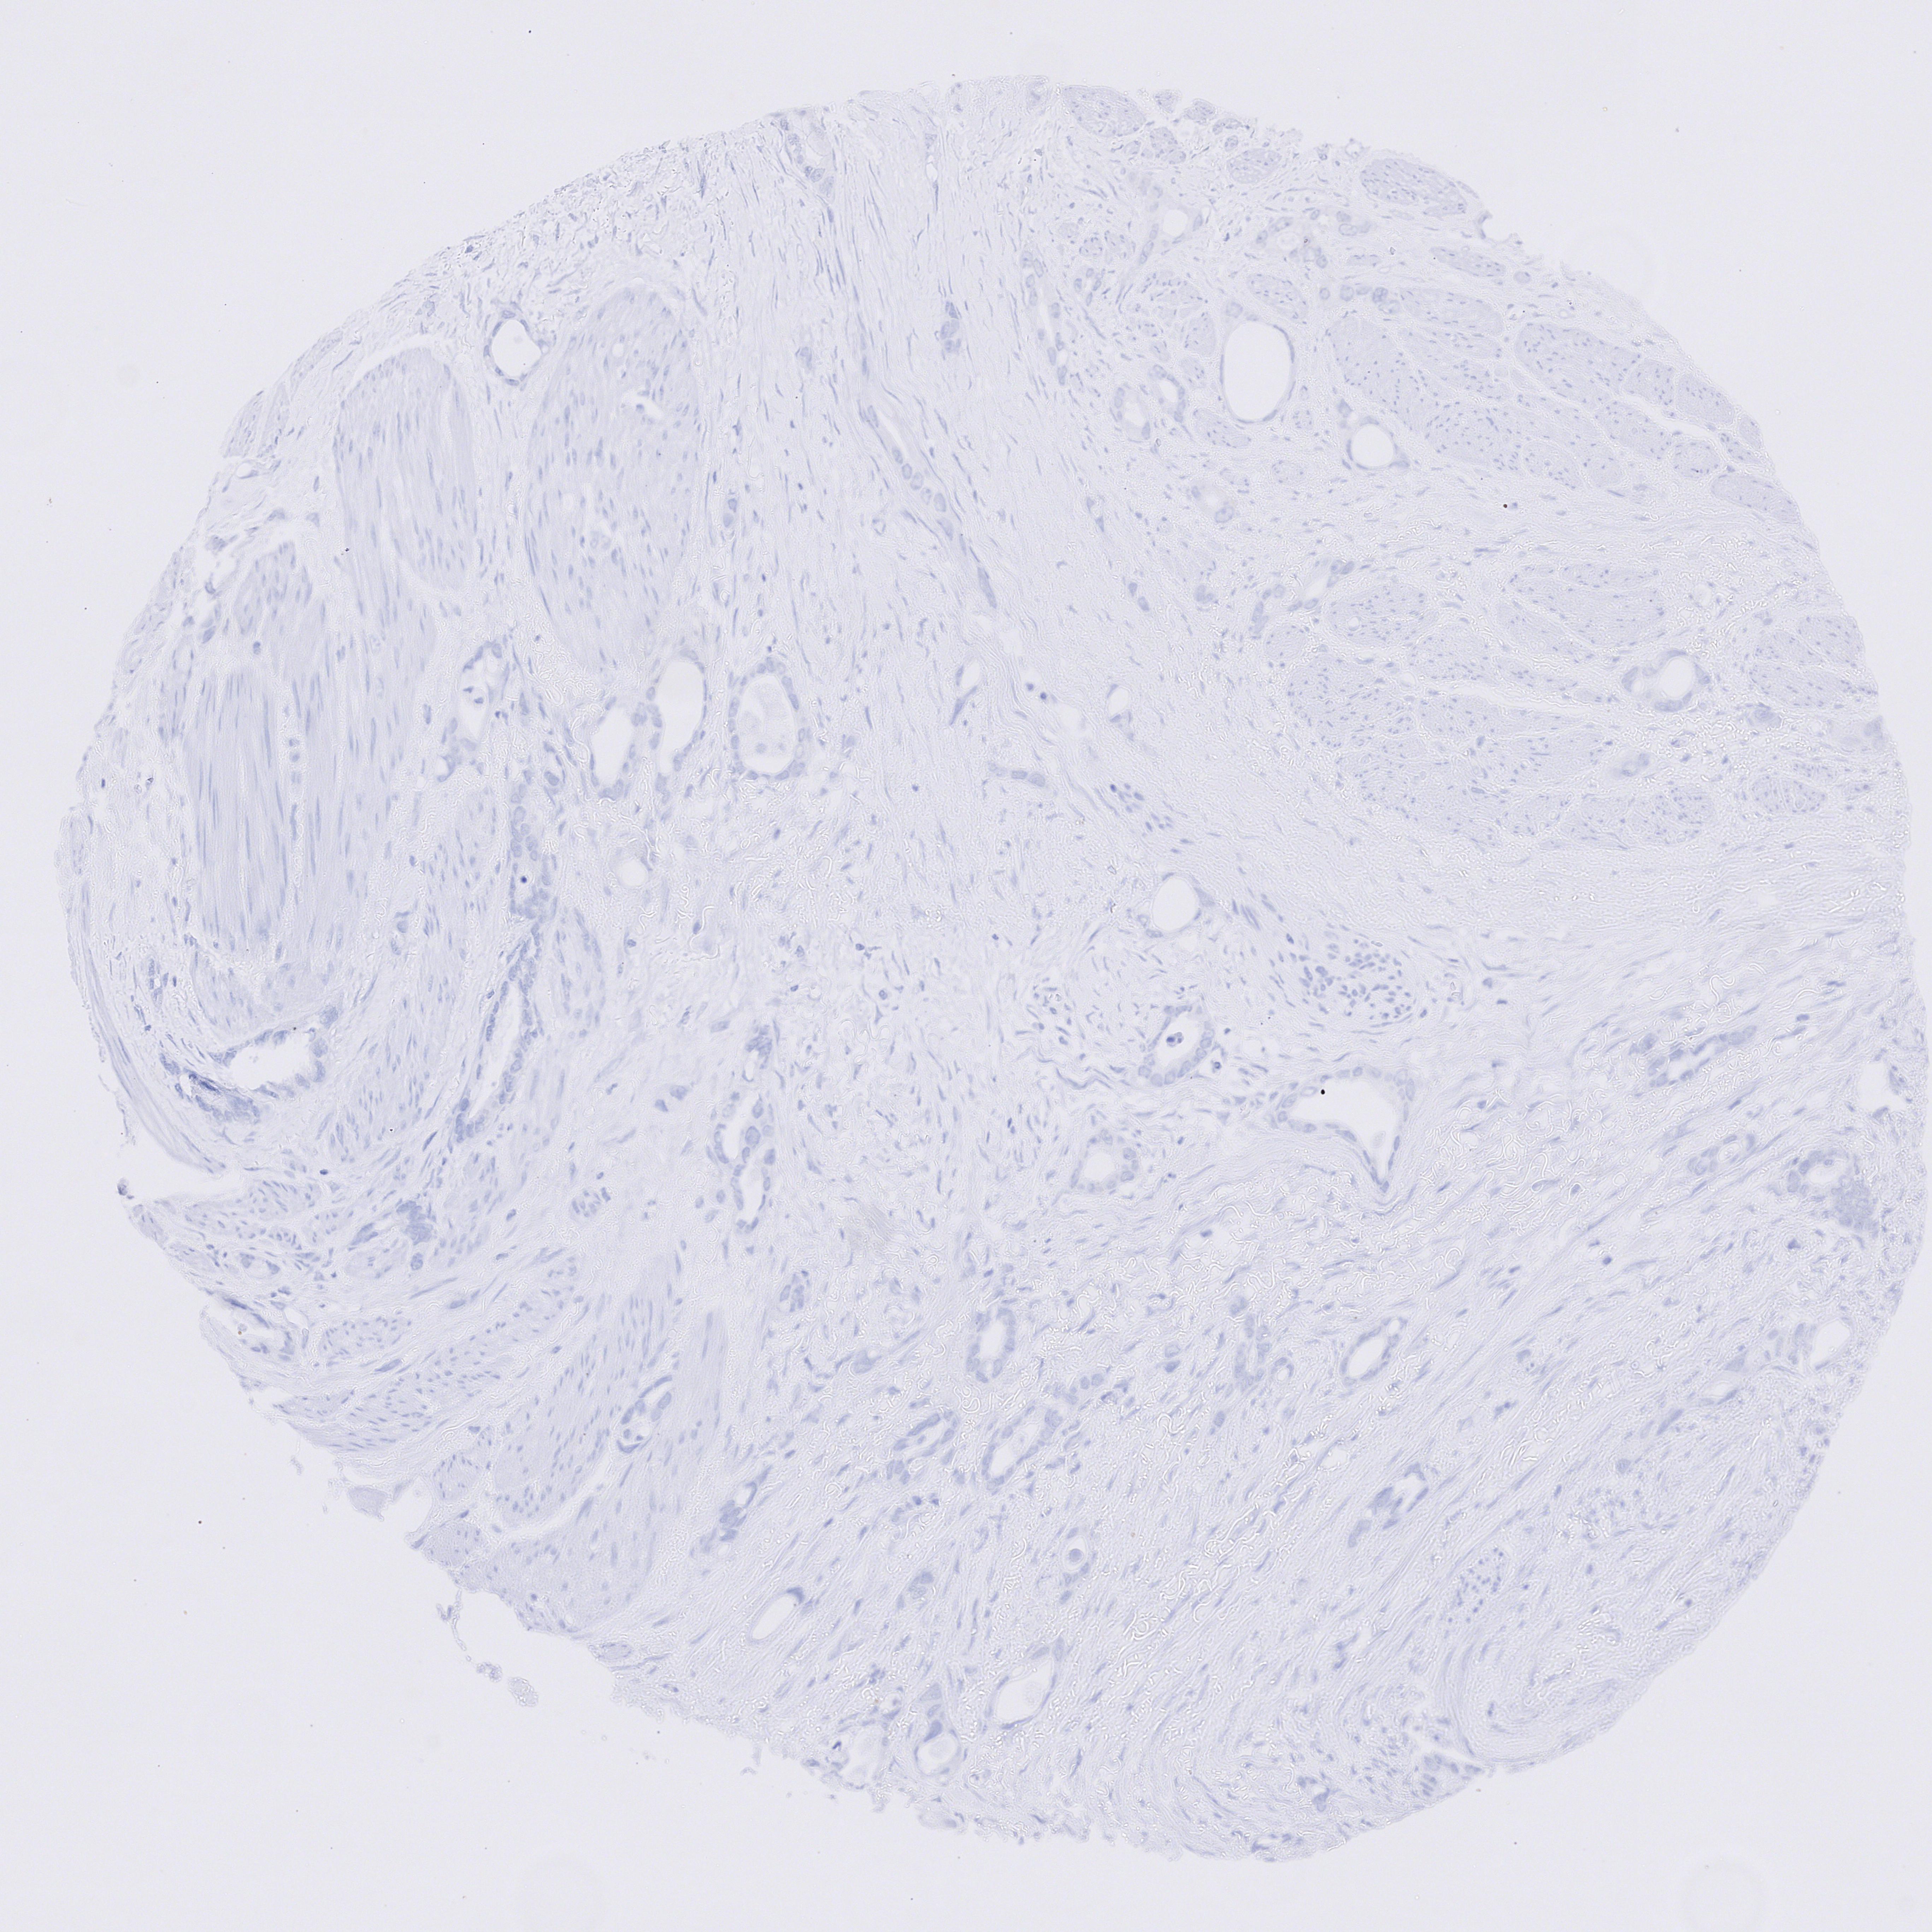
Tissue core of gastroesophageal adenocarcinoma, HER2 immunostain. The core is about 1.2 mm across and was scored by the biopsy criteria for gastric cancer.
HER2 score: 0
Interpretation: negative